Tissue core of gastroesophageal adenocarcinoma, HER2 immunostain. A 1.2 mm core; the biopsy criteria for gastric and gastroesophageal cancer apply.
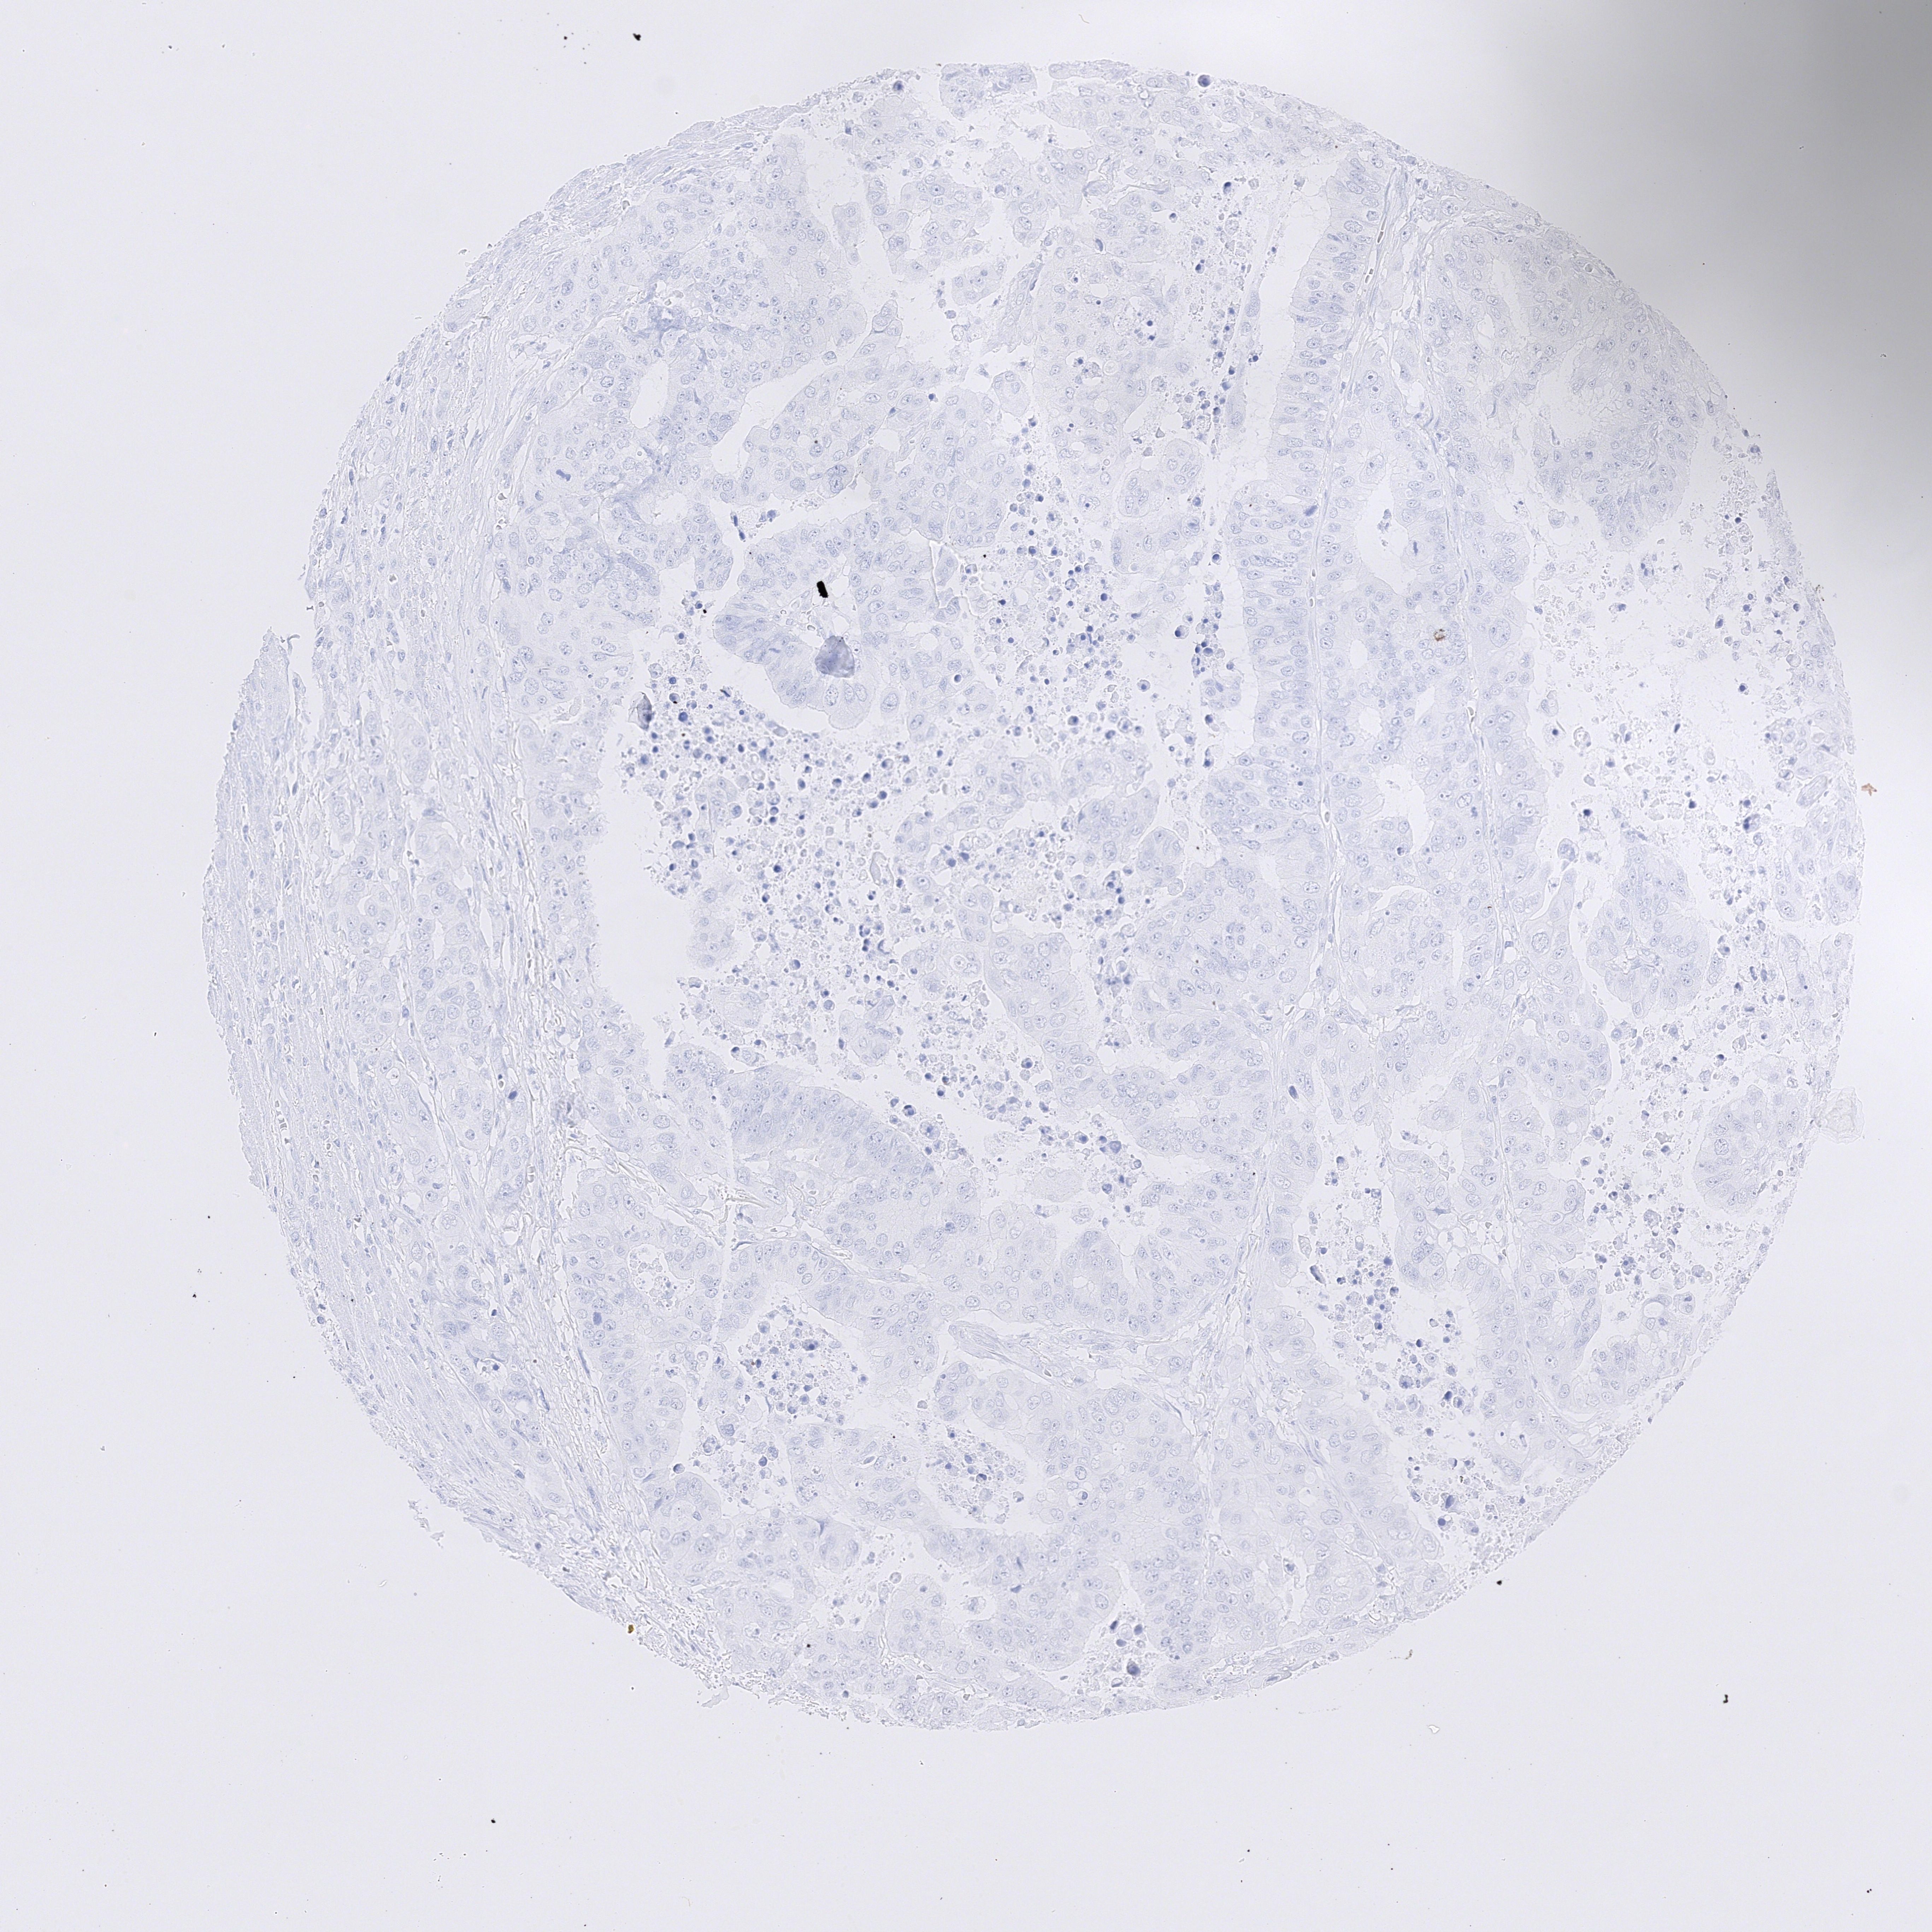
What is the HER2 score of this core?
HER2 IHC score 0, defined as no group of 5 or more tumor cells with membrane staining. The result is negative.